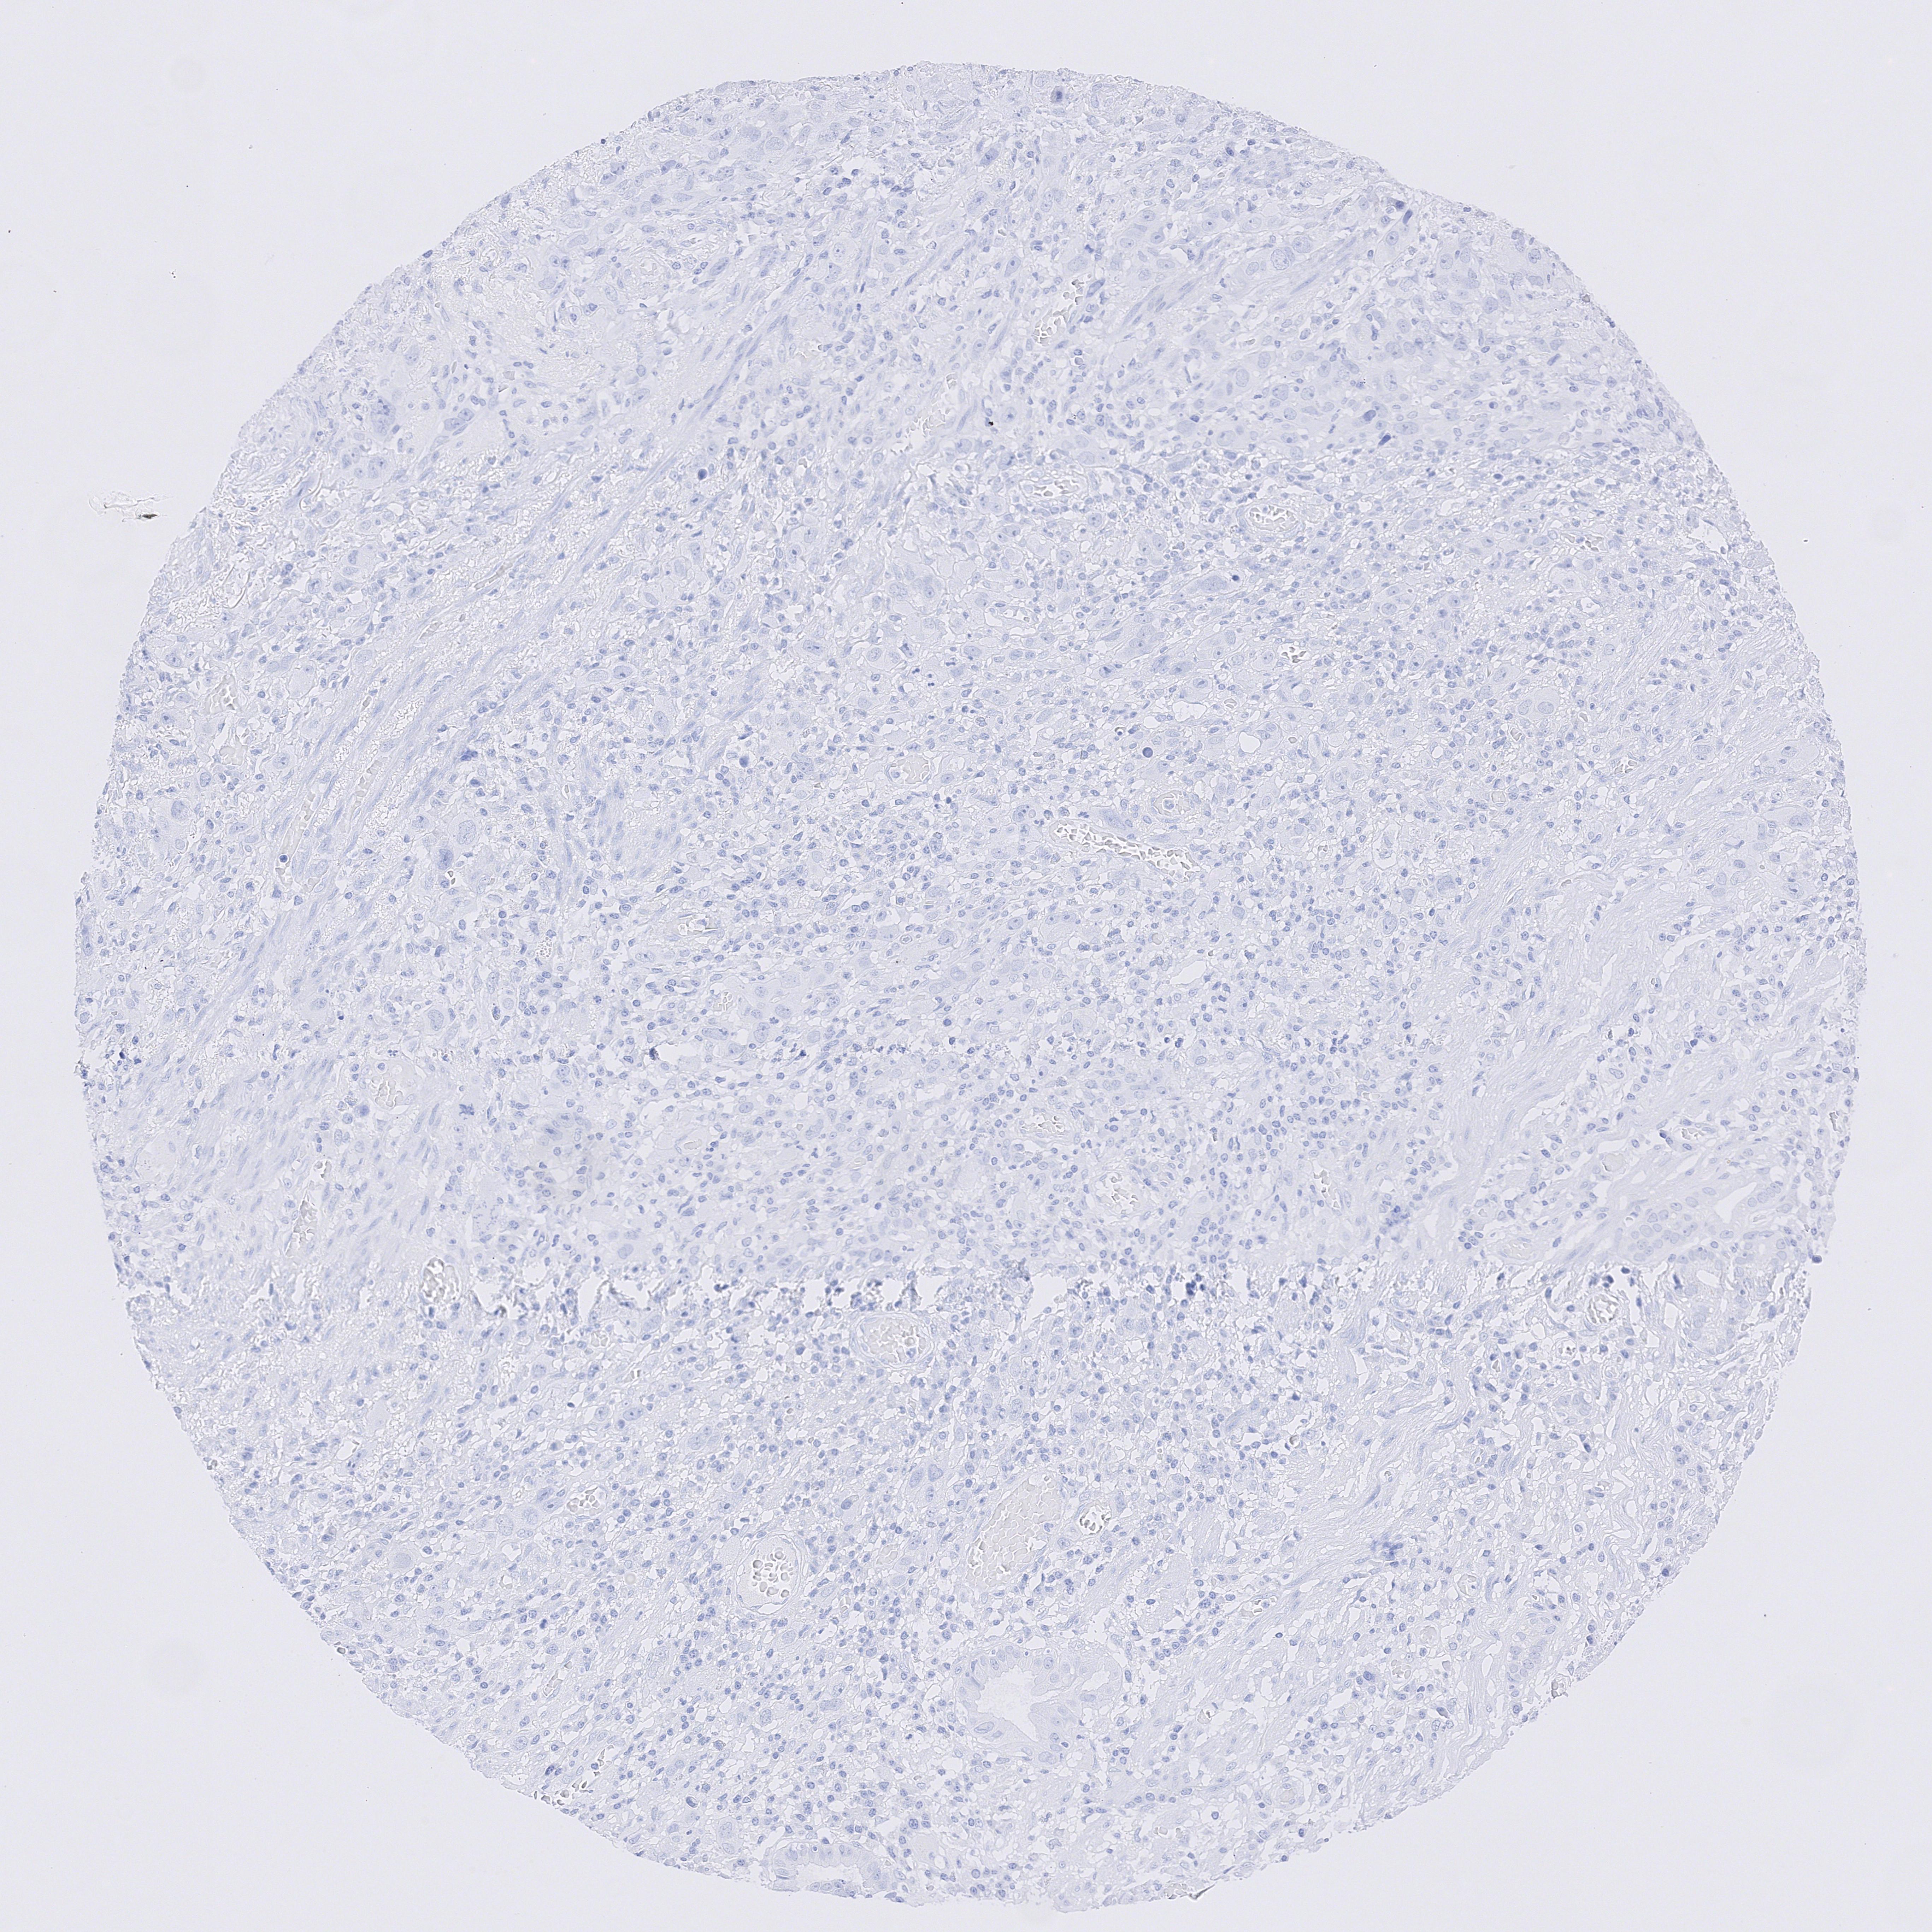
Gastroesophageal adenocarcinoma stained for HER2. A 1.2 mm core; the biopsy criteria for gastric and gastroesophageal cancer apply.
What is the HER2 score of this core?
HER2 score: 0, negative. This score means no membrane staining, or staining in fewer than 5 tumor cells.